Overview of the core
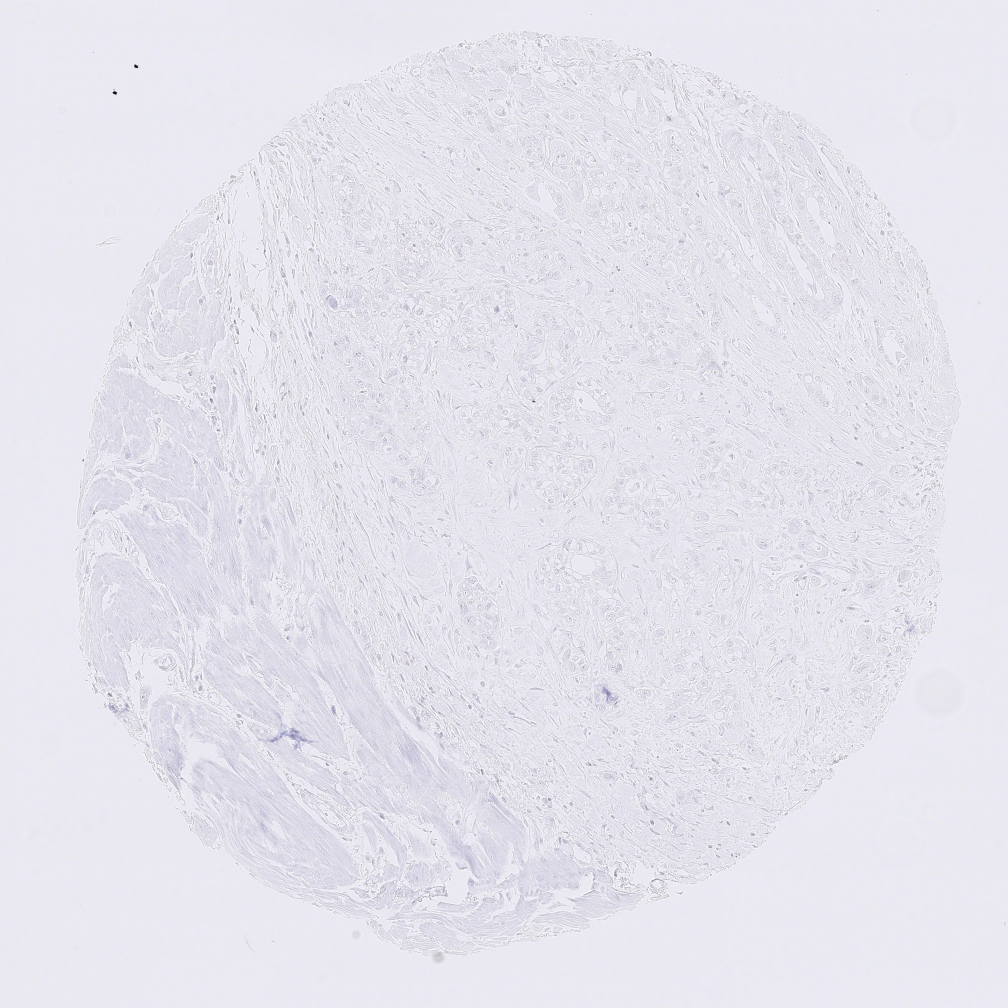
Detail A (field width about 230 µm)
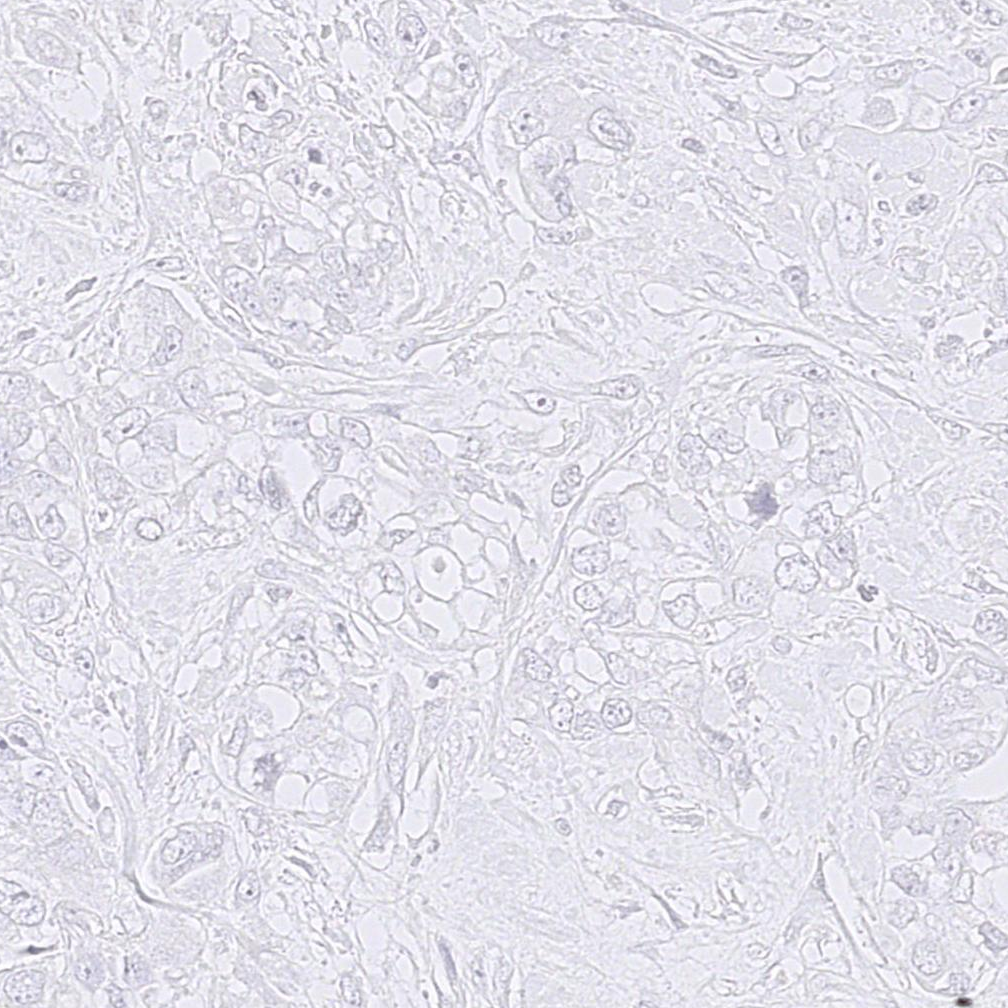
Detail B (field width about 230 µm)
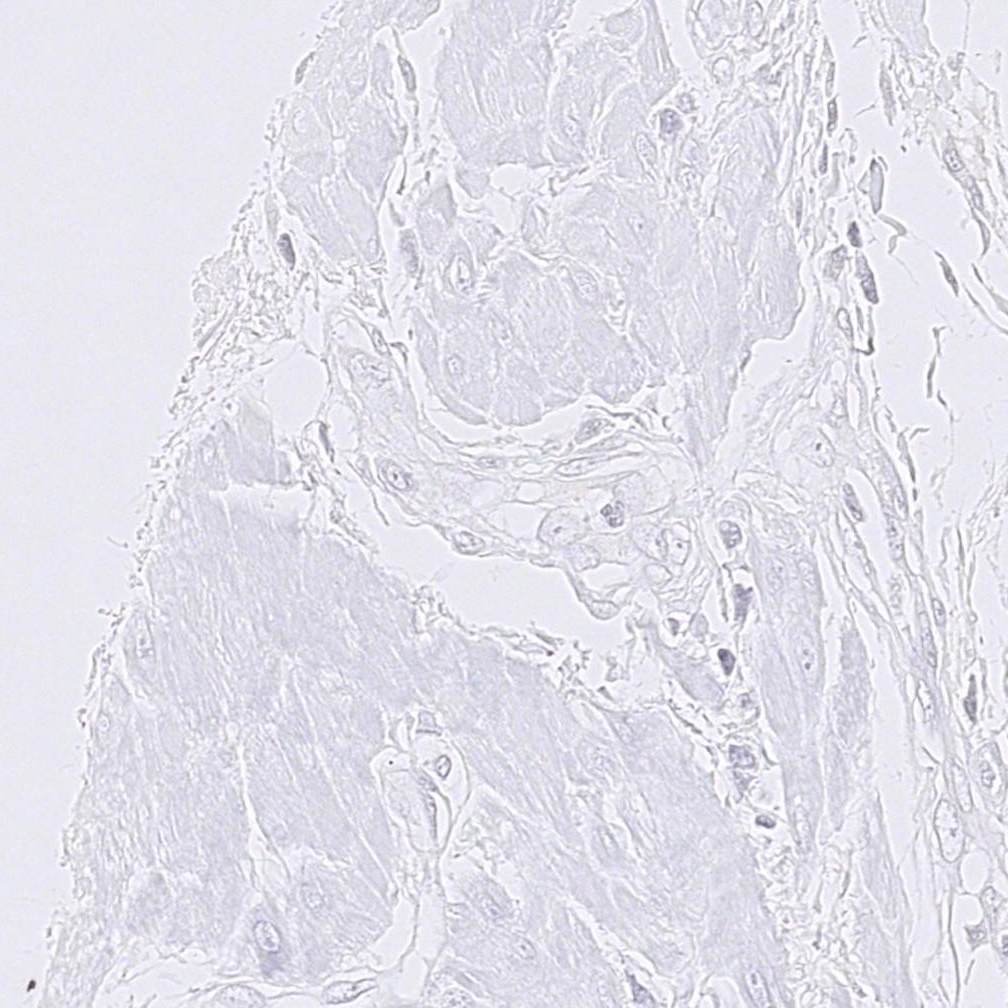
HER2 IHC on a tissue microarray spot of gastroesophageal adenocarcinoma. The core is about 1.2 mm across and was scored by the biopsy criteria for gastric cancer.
Negative for HER2 by immunohistochemistry (score 0).